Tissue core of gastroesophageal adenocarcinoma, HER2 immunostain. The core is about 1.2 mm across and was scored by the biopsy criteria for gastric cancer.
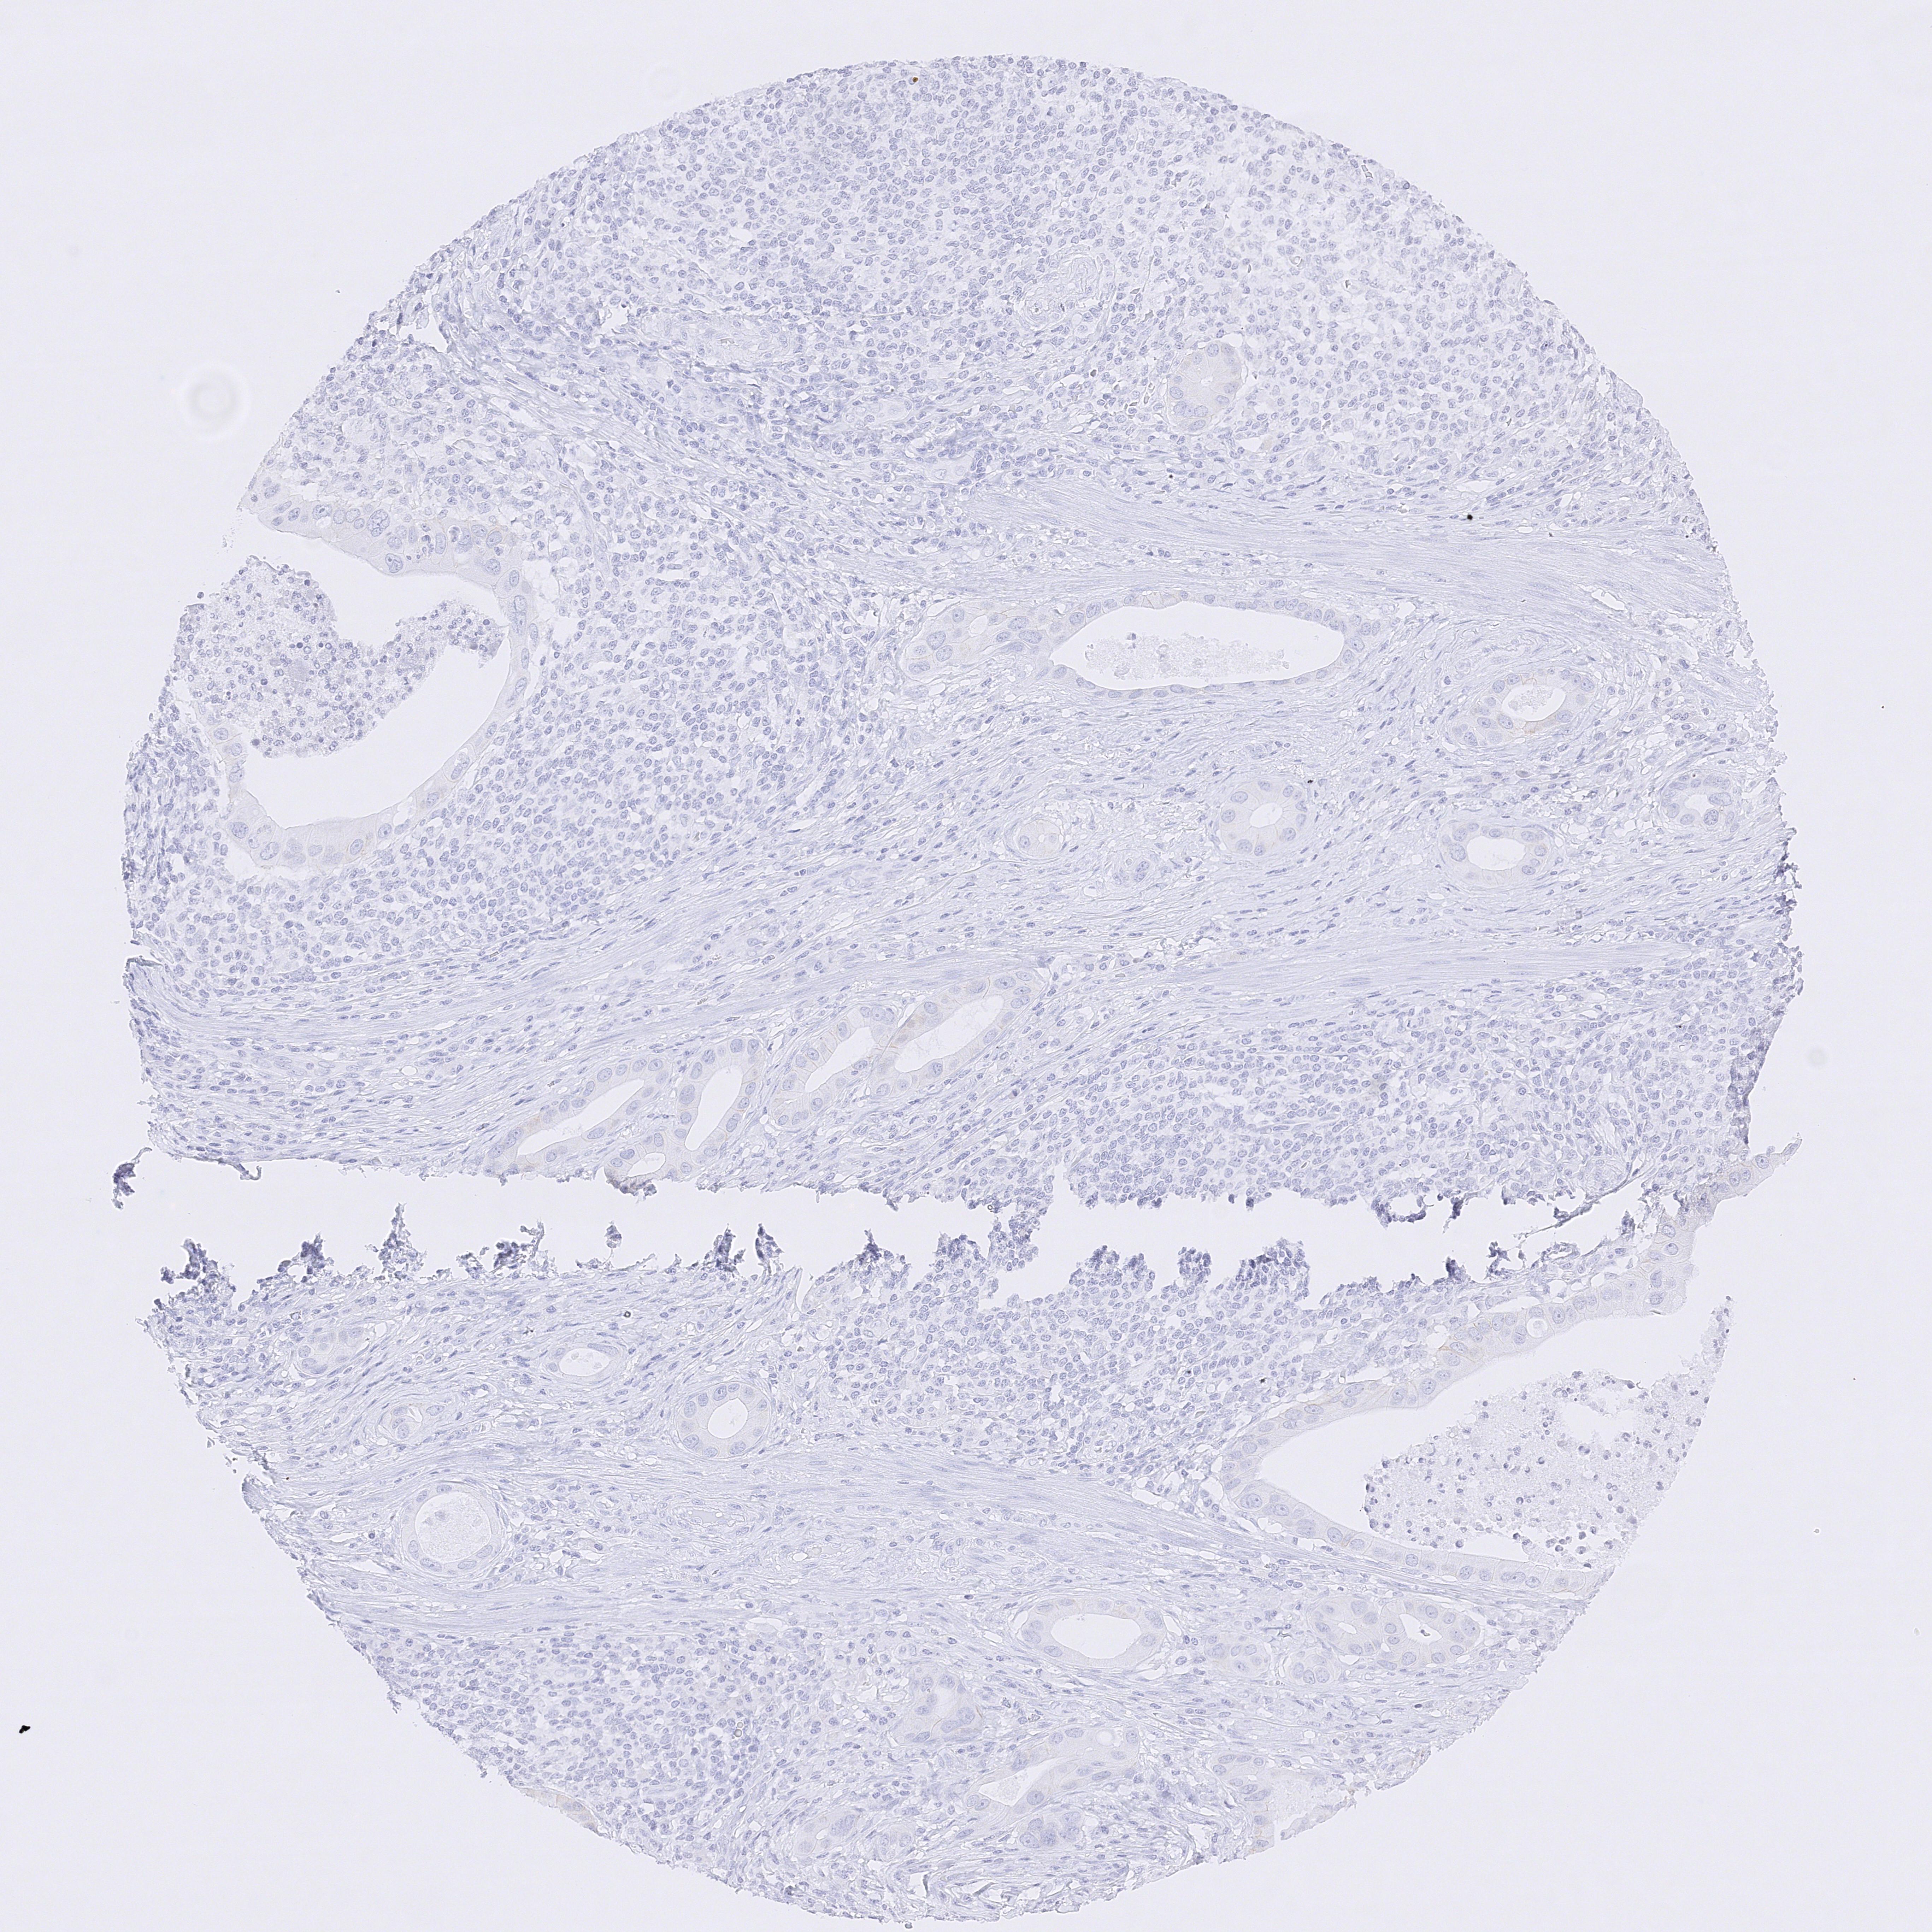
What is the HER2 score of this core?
Negative for HER2 by immunohistochemistry (score 0).